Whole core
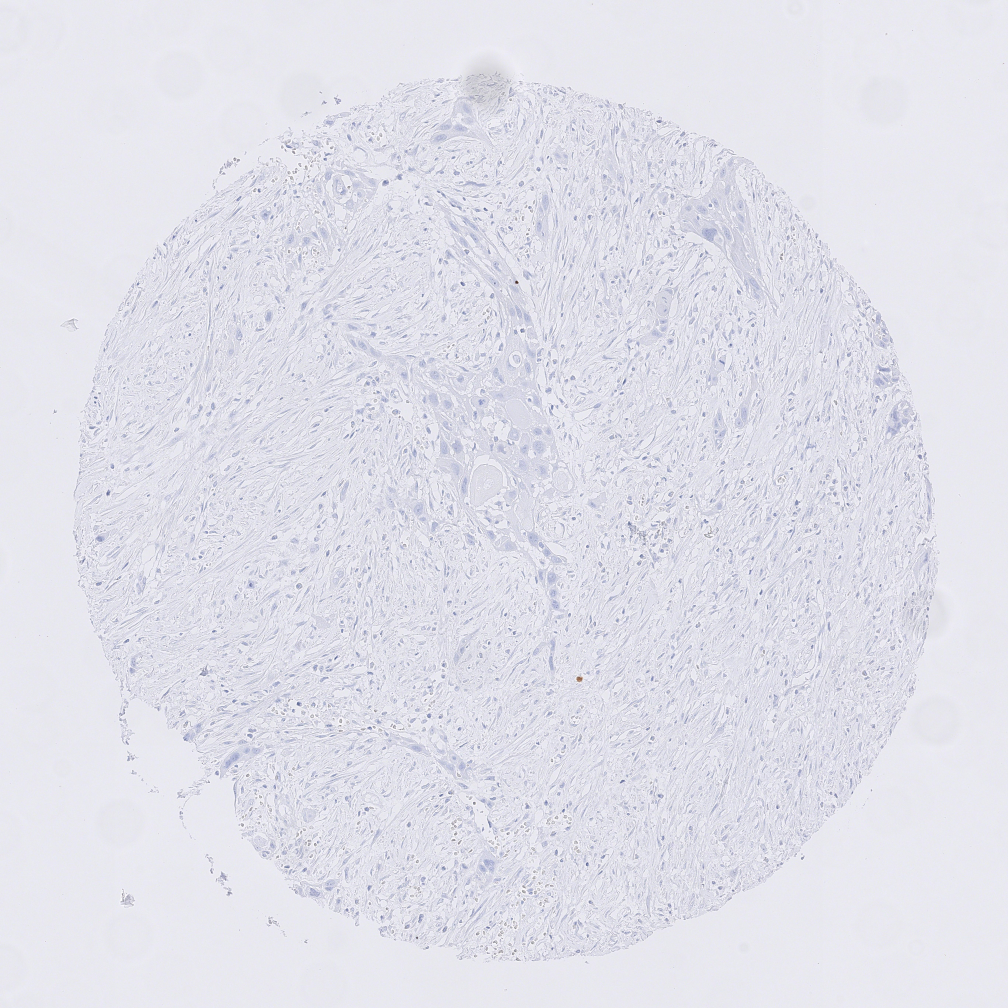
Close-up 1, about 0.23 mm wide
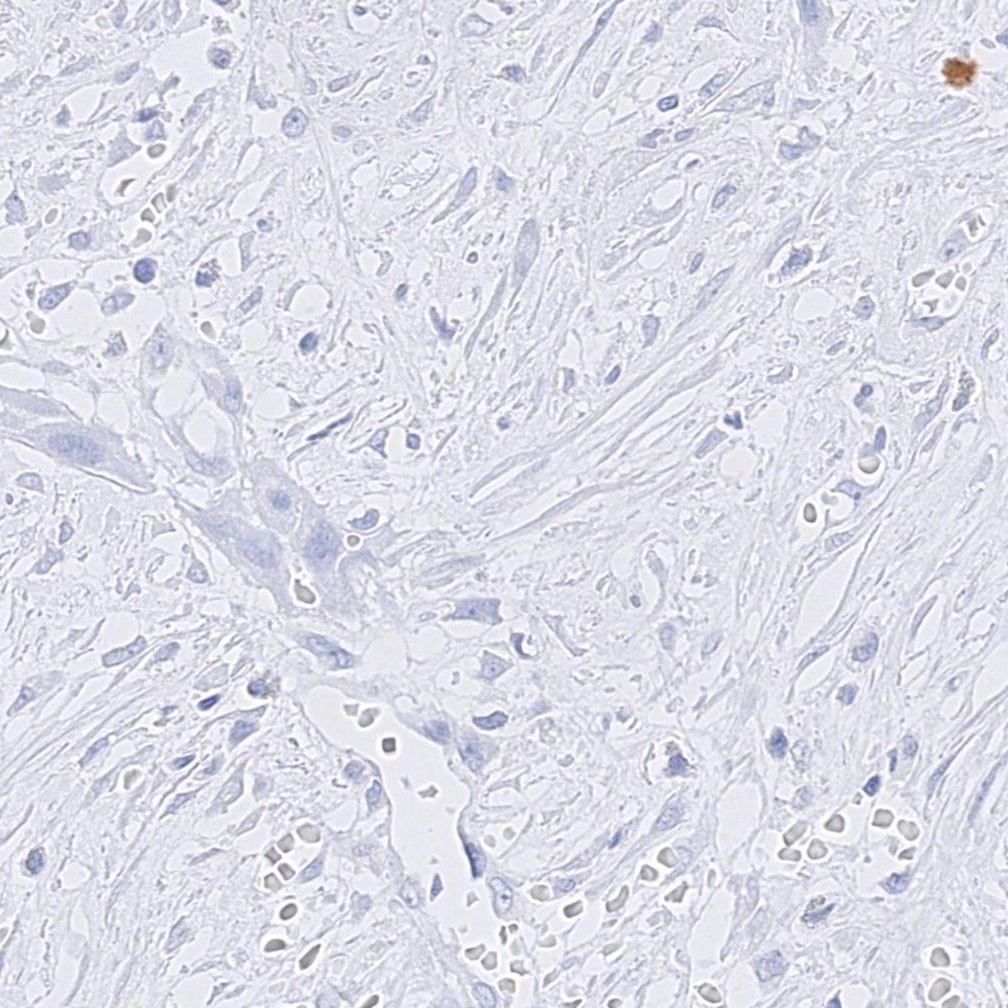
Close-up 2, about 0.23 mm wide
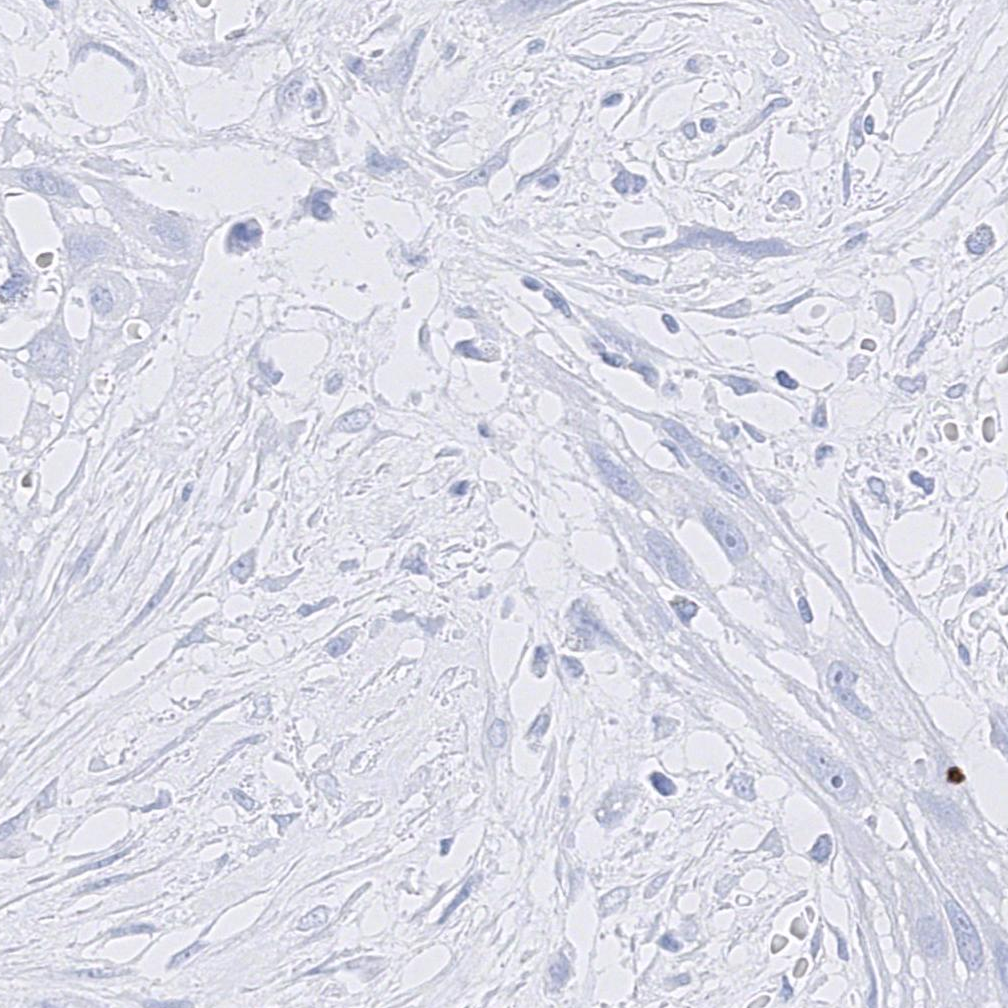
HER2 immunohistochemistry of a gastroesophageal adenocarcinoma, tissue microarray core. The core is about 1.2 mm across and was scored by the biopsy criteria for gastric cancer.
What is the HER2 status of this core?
HER2 status: negative.